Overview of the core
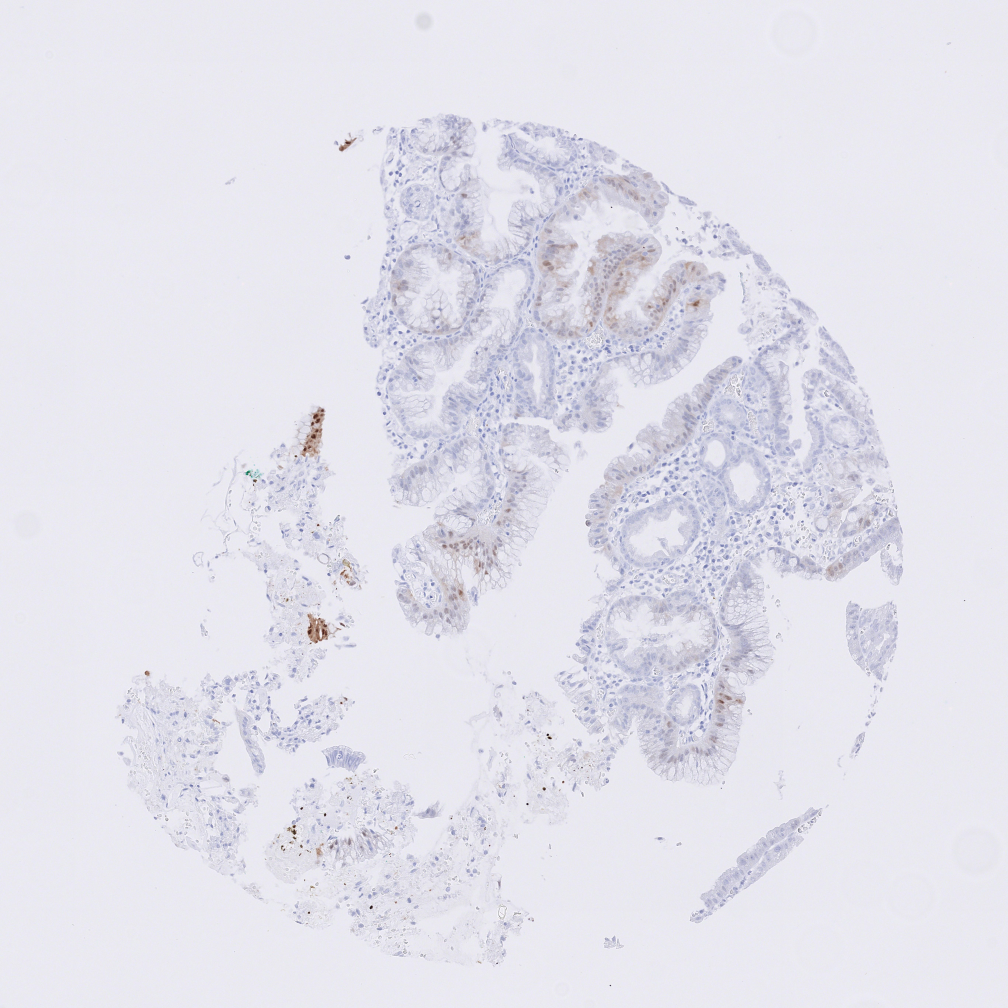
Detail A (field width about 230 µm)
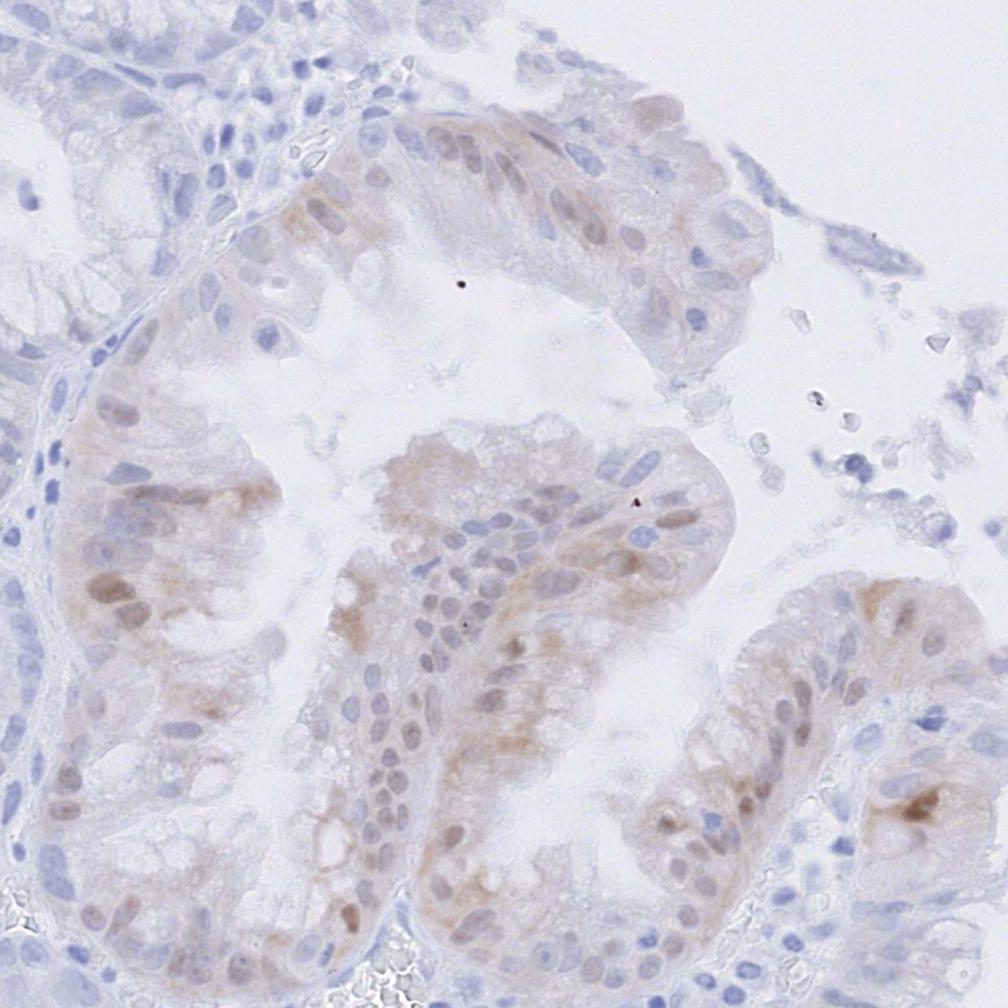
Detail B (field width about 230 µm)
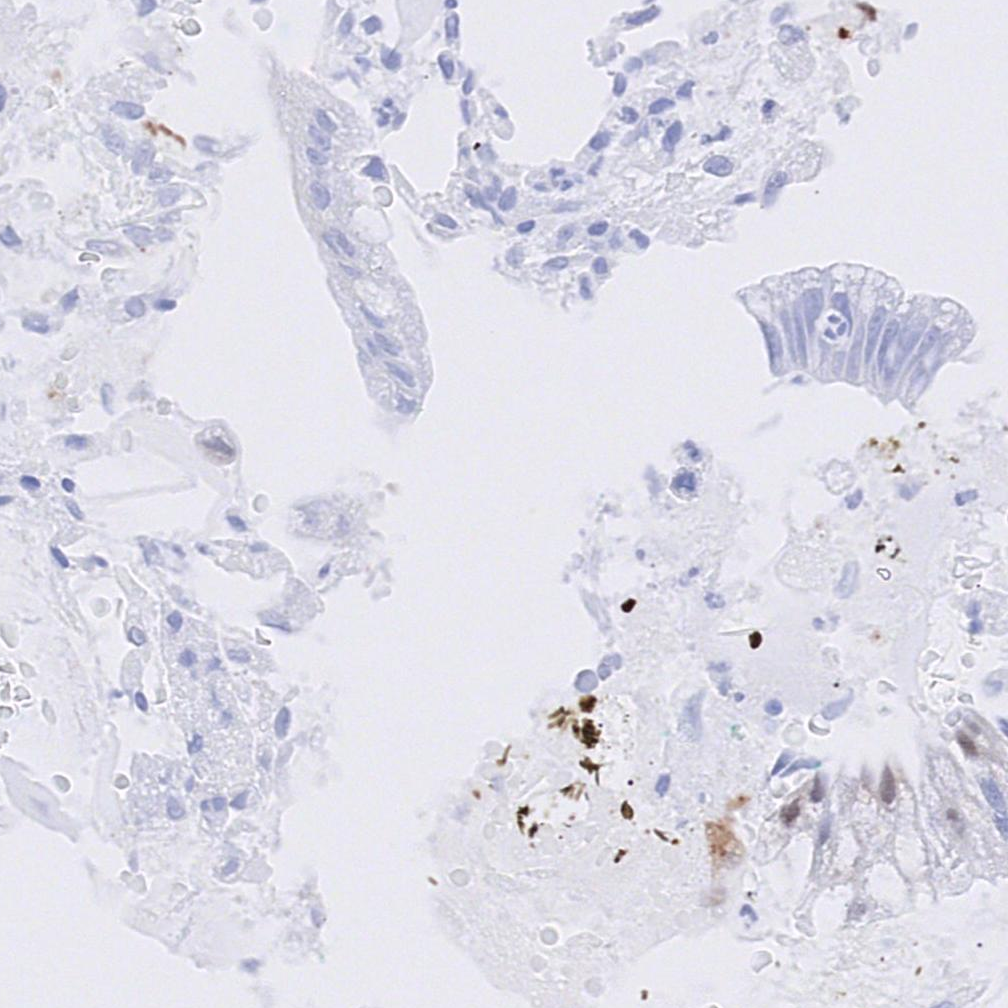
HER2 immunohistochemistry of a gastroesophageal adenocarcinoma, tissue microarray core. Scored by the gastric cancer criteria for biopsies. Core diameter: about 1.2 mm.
IHC score: 0
Interpretation: negative